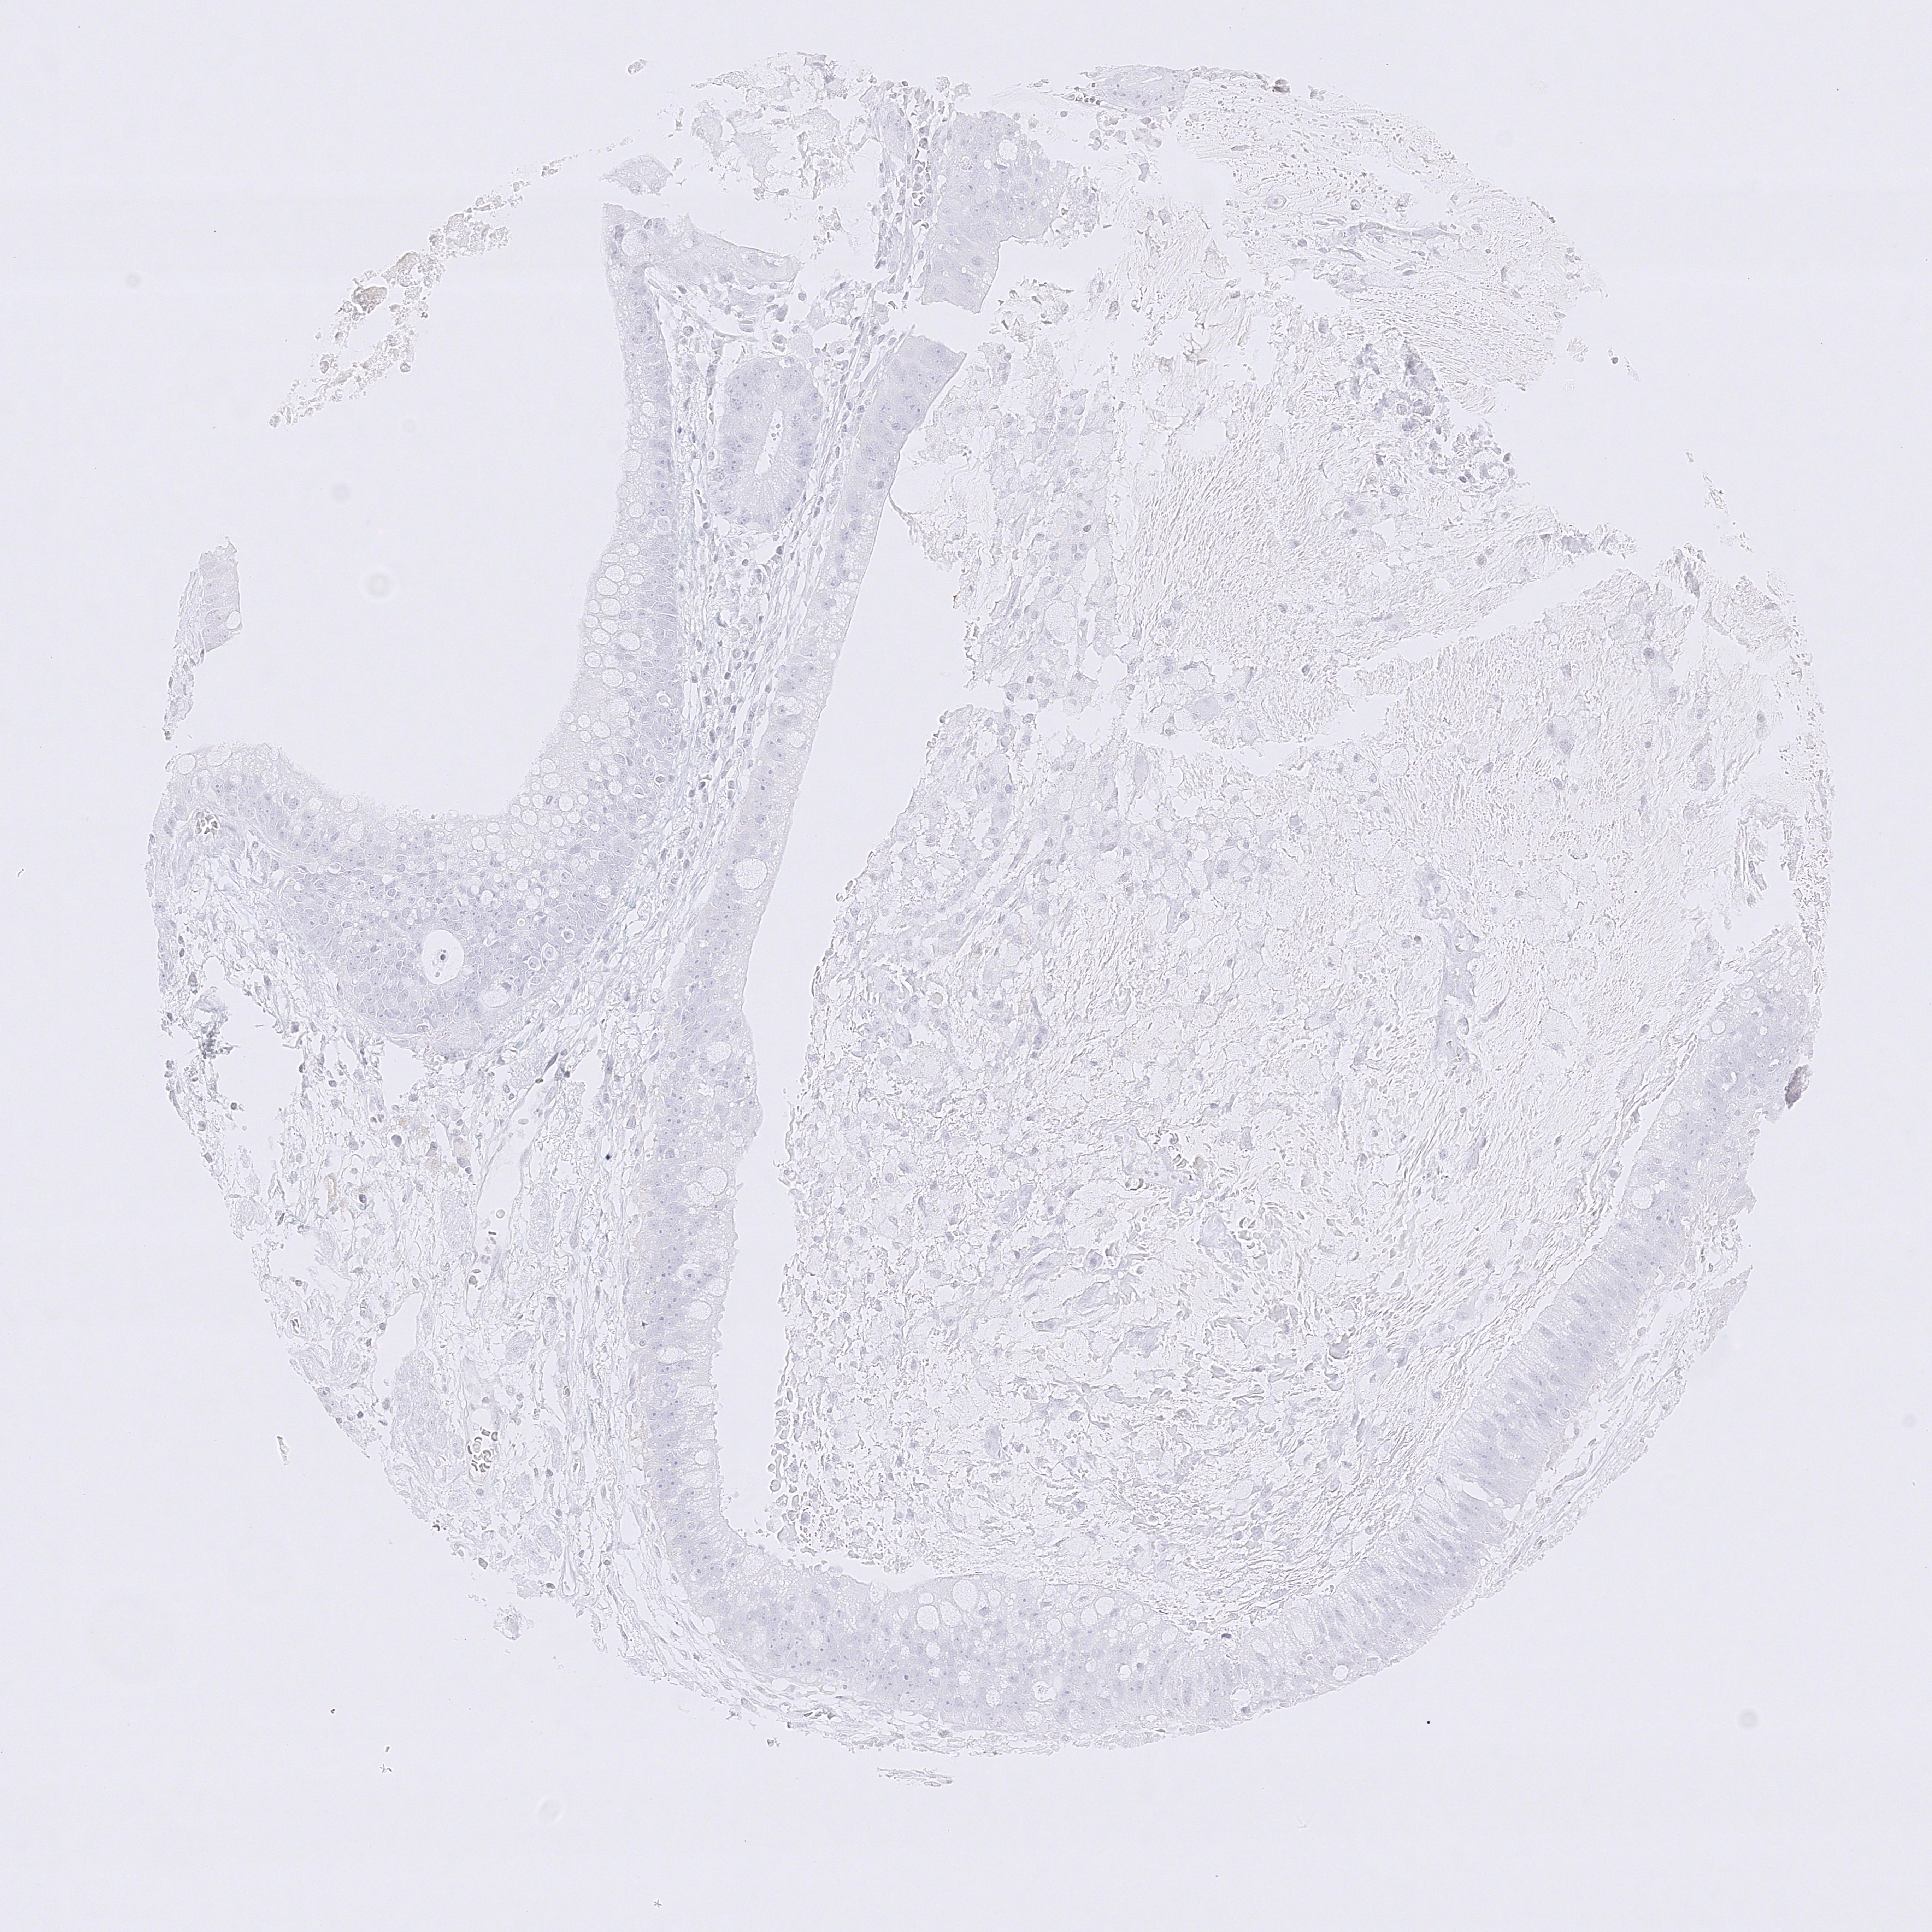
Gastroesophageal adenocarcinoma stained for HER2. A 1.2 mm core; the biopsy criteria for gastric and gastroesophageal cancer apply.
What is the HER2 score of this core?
HER2 IHC score 0, negative.